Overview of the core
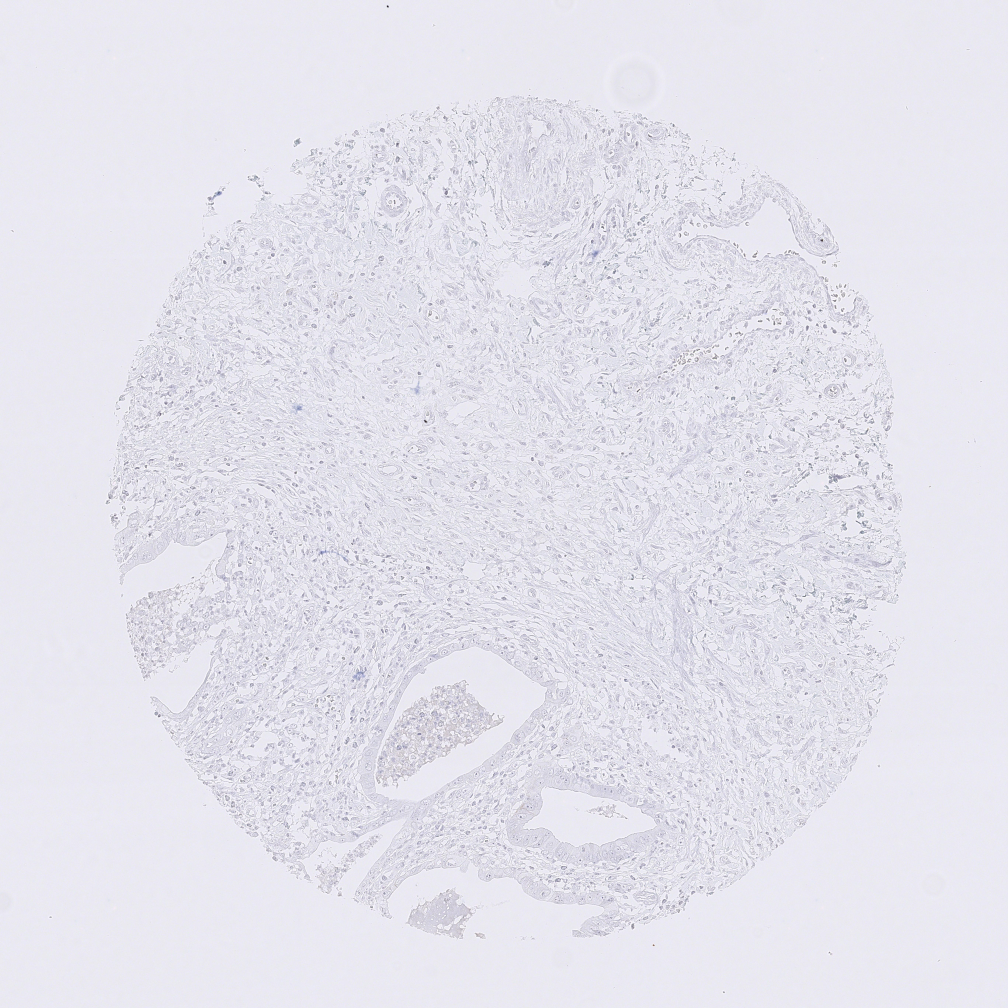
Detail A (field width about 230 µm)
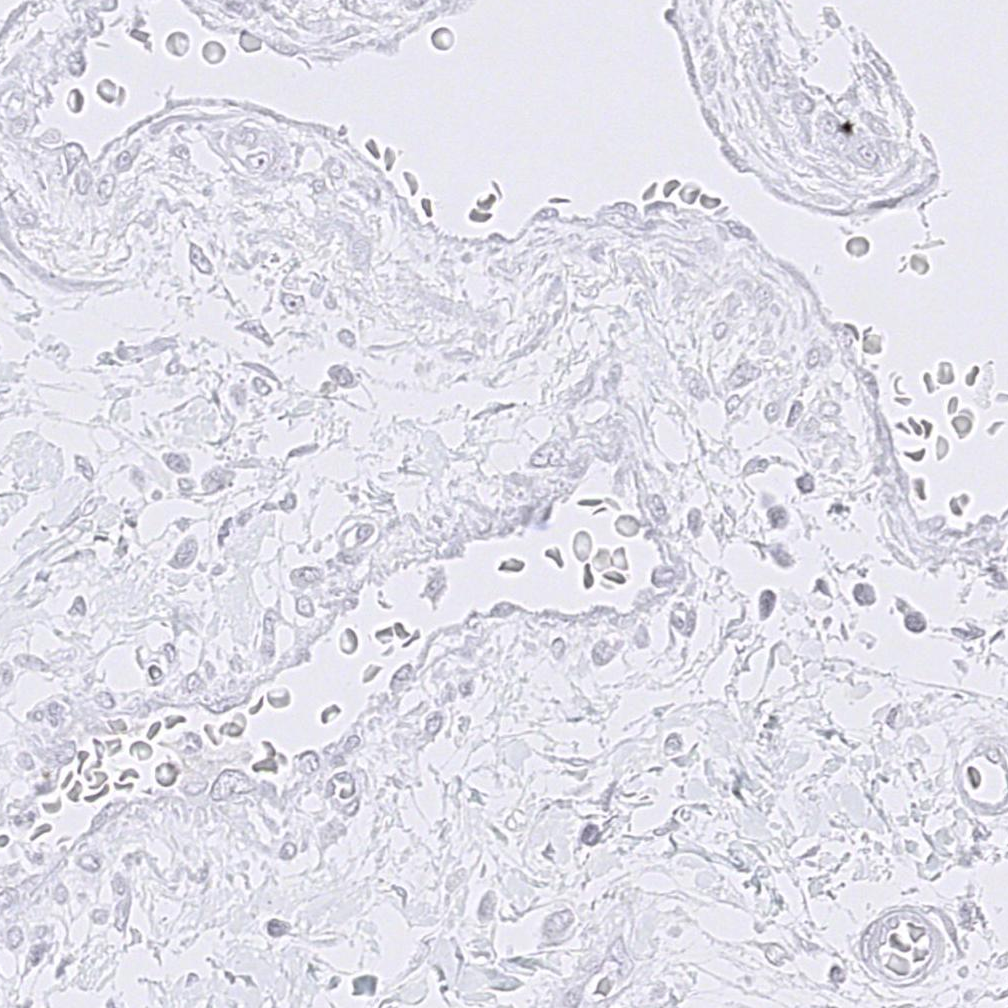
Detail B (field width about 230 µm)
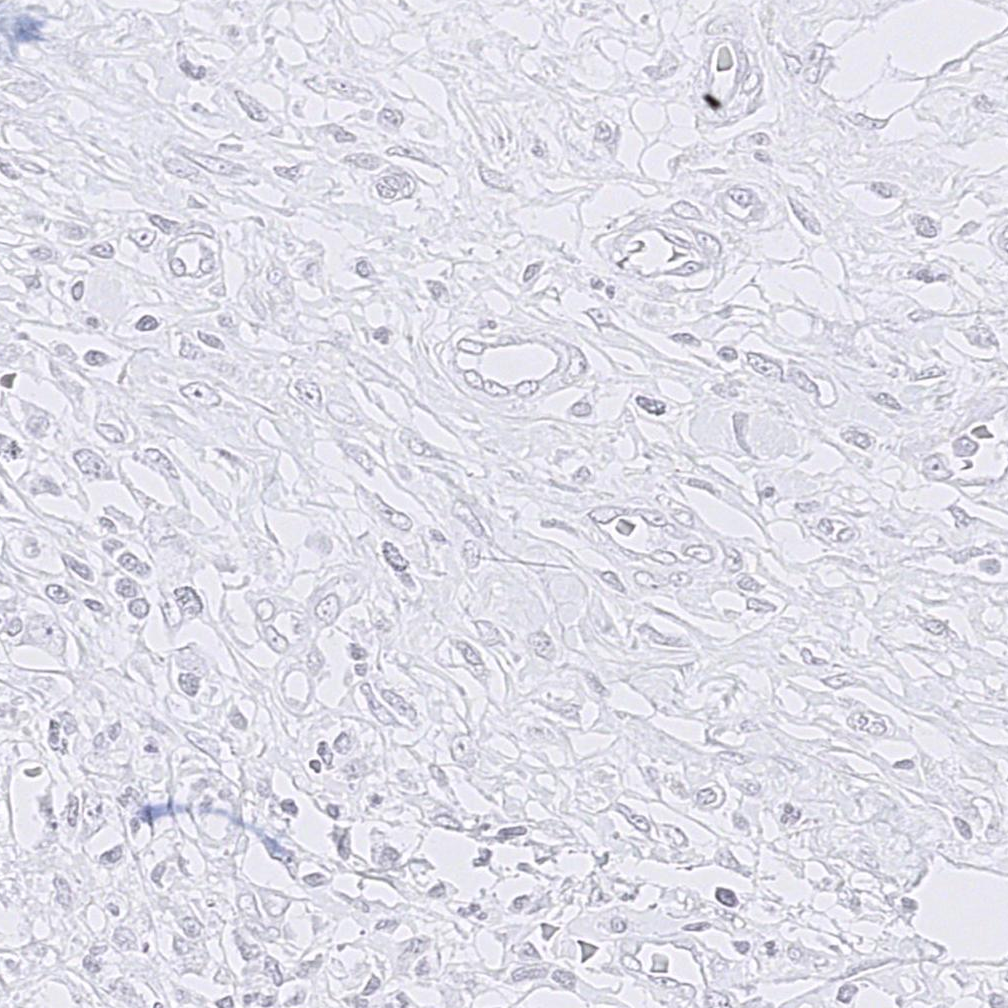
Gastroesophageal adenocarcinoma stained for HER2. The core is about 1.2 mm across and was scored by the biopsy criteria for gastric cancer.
HER2 IHC score: 0
Interpretation: negative